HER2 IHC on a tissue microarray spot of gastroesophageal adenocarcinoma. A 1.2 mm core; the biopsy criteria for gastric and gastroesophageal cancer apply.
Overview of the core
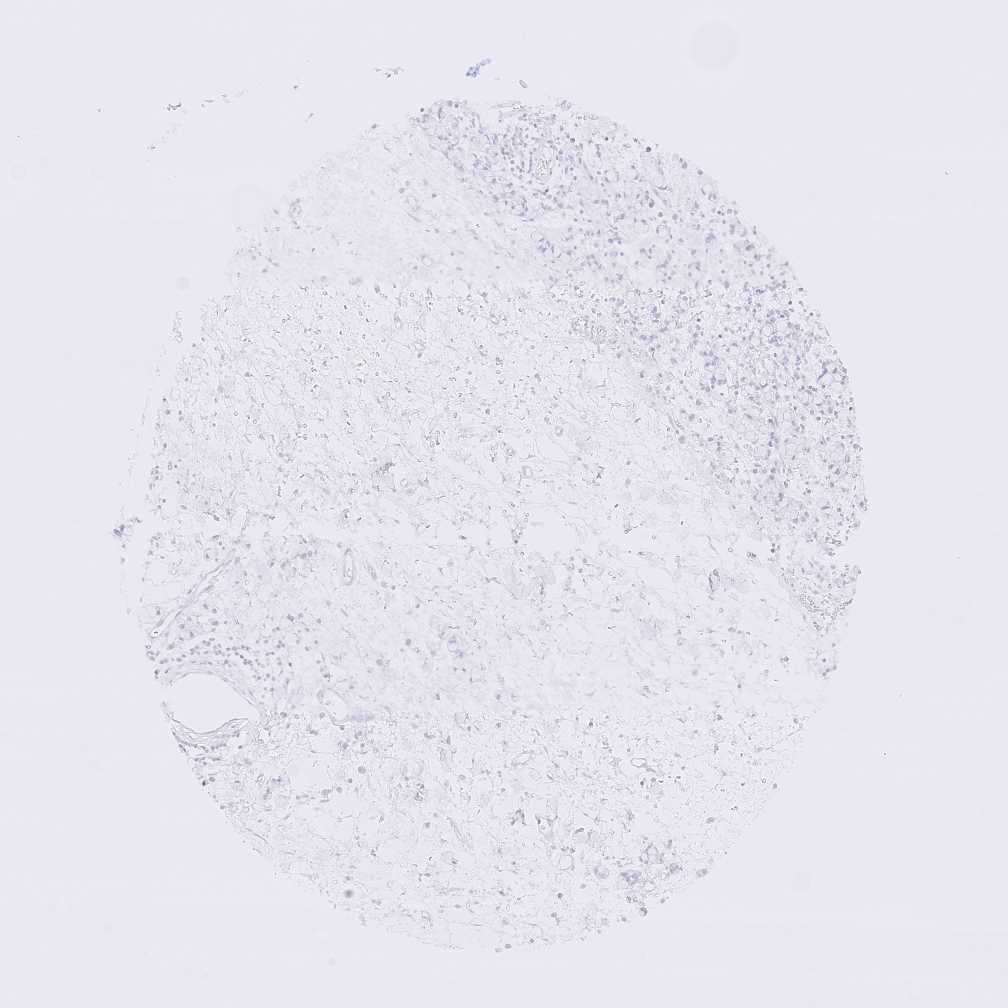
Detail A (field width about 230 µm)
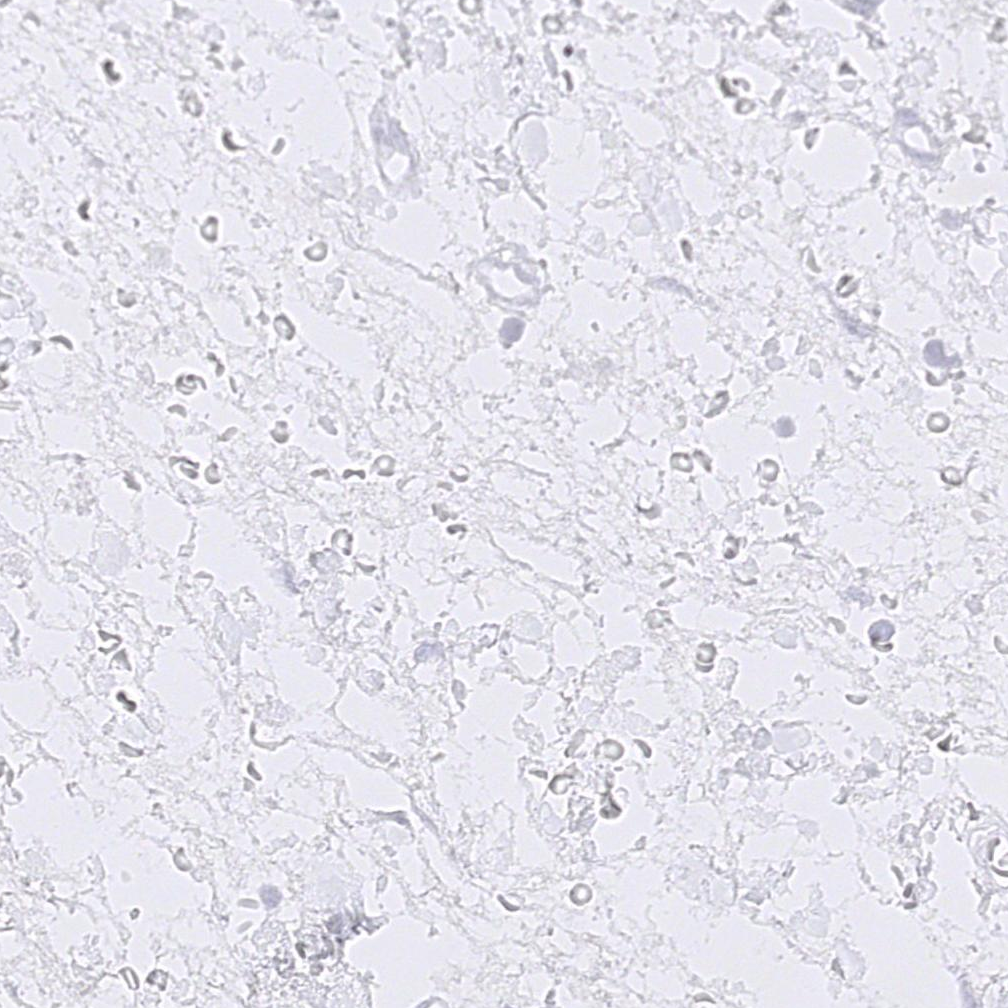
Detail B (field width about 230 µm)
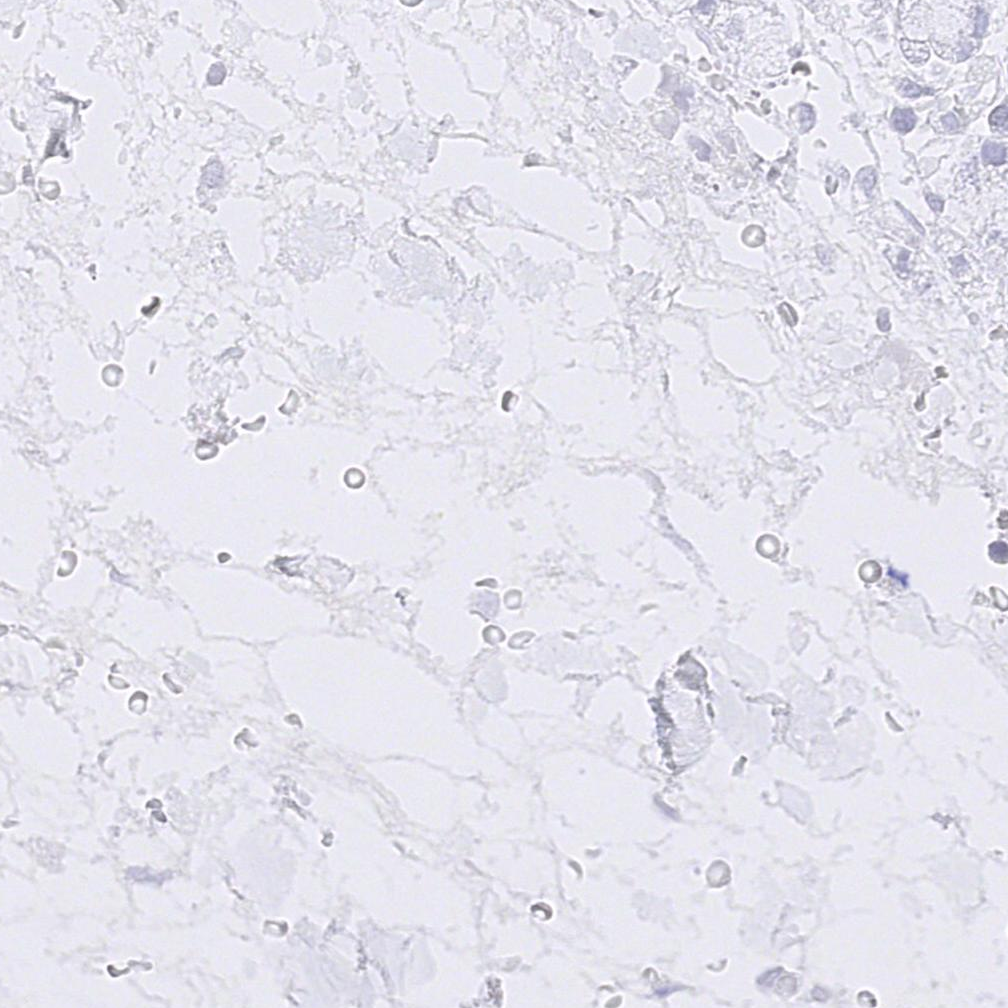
IHC score 0, negative.